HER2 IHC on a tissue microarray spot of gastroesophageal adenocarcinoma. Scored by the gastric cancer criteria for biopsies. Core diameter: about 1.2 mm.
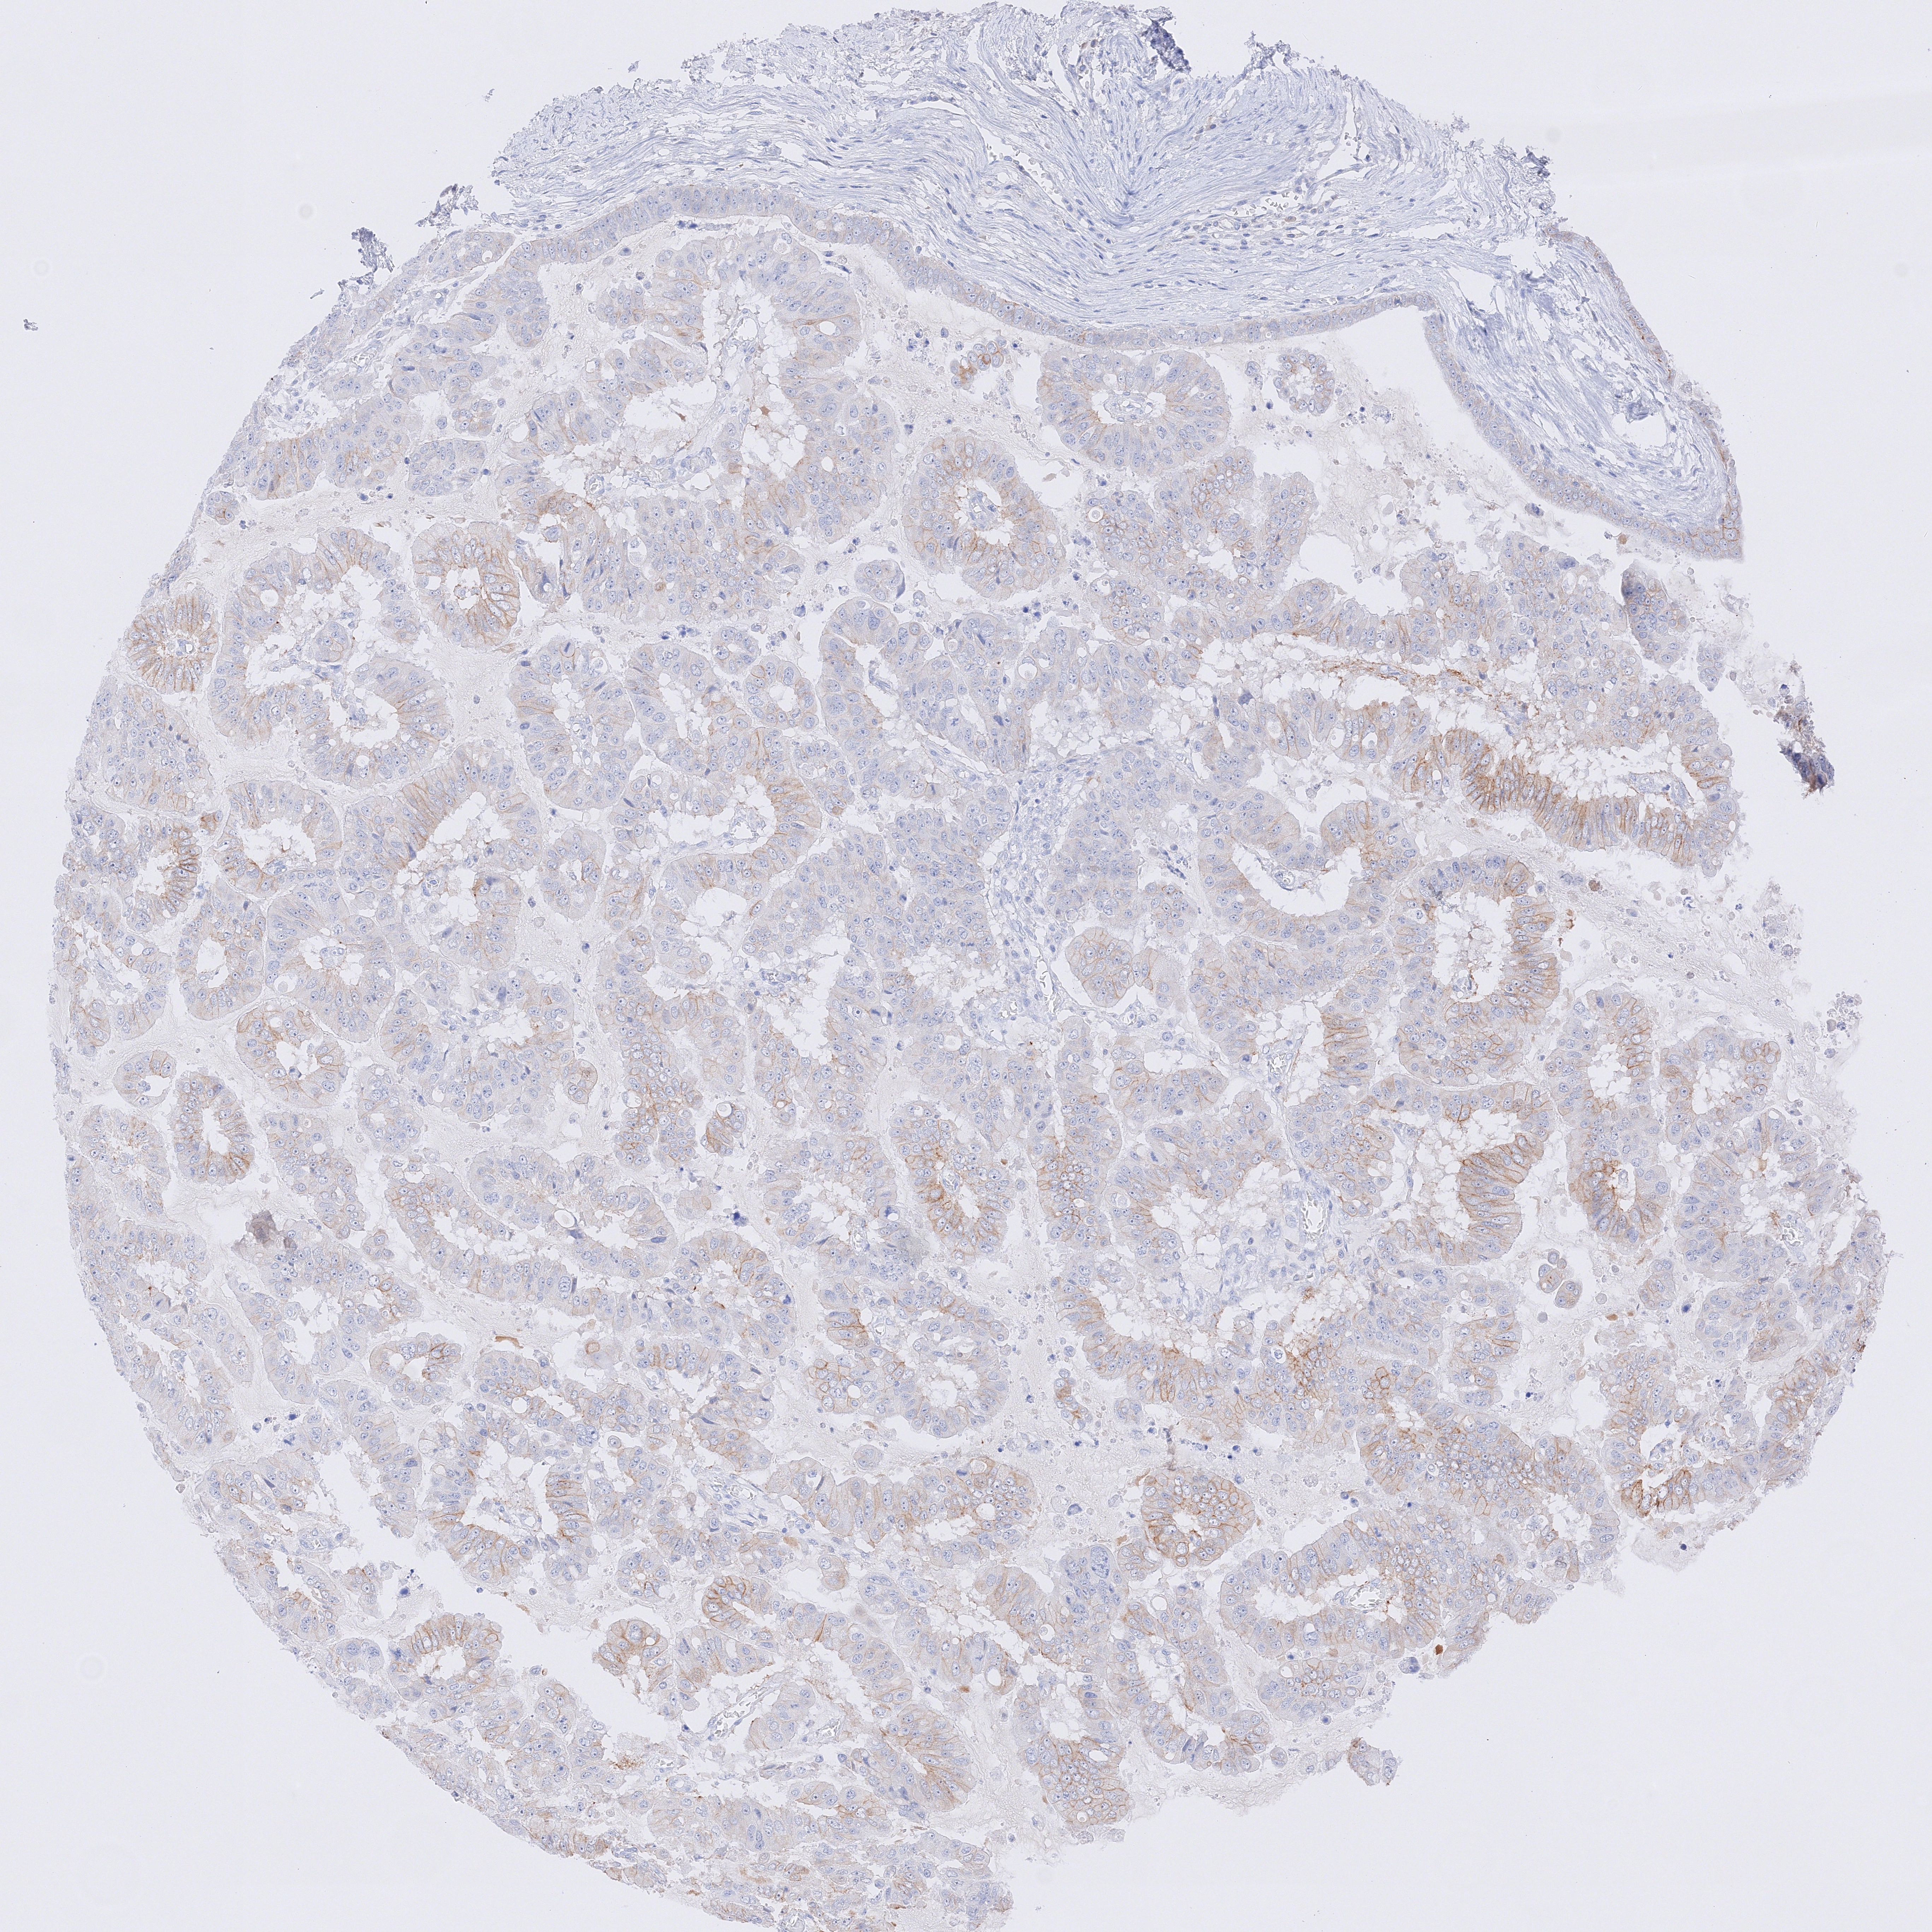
HER2 status: negative